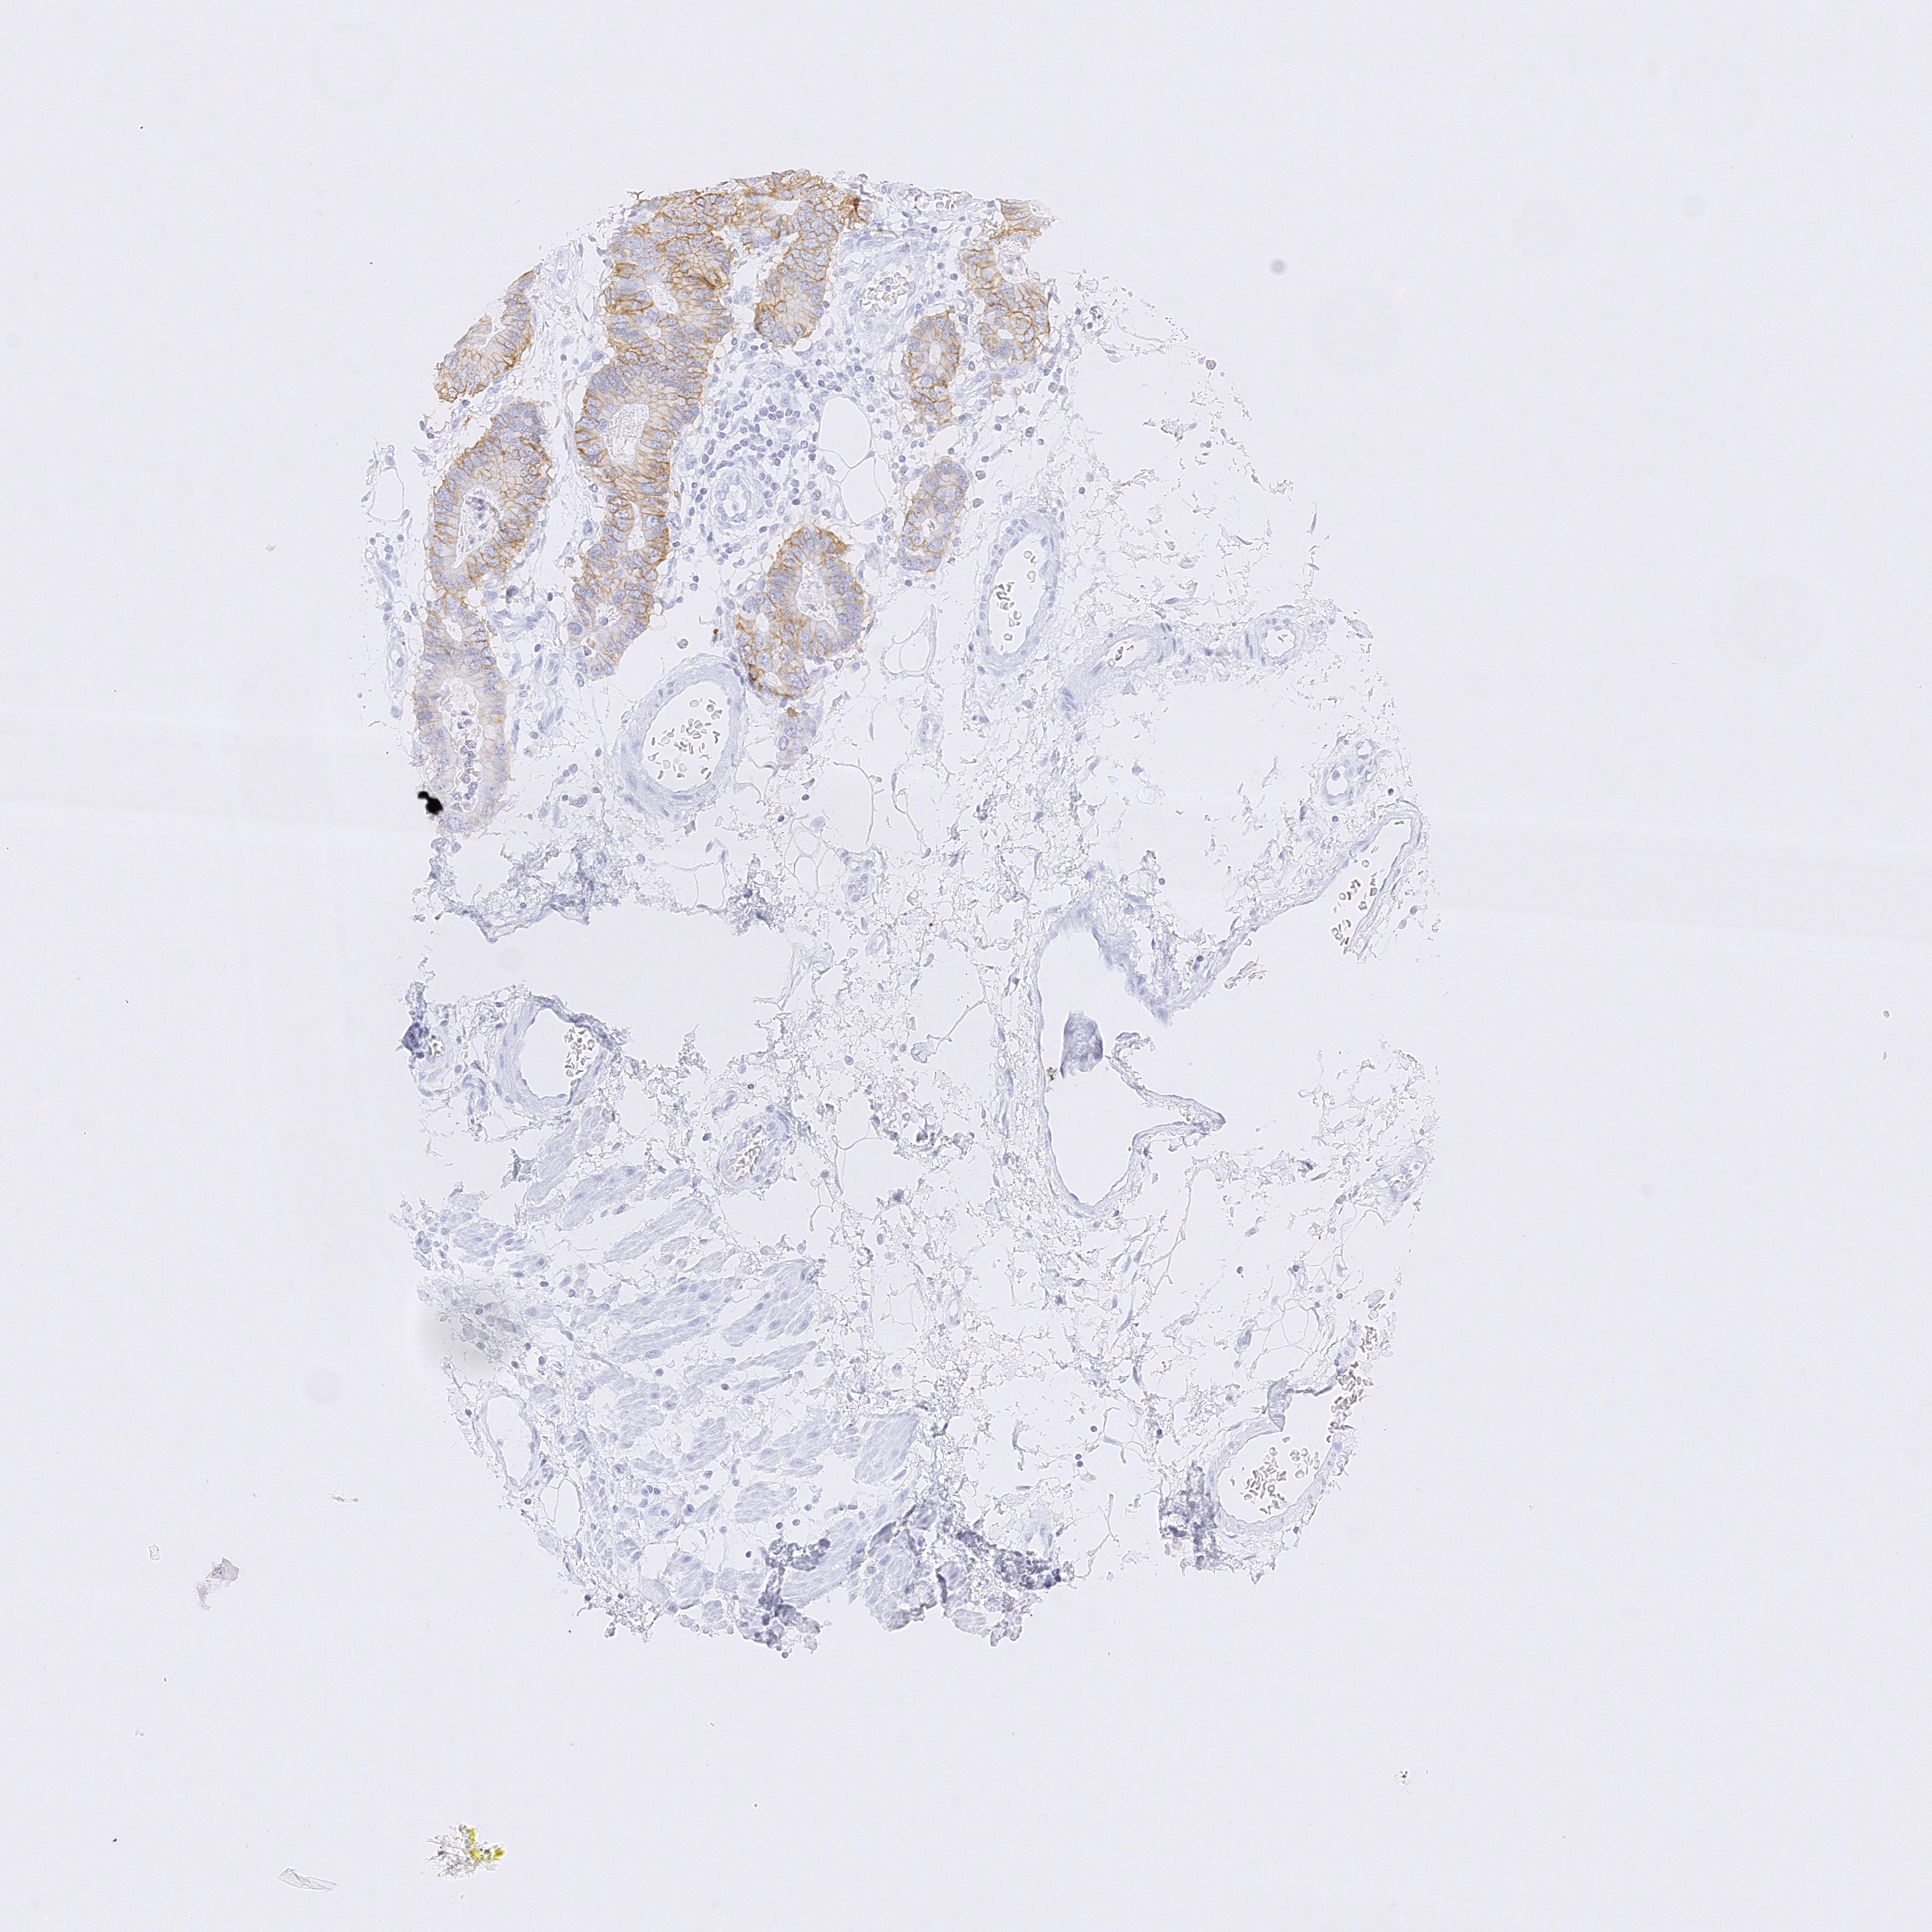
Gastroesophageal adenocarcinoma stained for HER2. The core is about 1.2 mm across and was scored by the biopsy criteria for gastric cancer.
{"her2_ihc_score": "2+", "interpretation": "equivocal"}
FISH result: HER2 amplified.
Final HER2 status: positive.